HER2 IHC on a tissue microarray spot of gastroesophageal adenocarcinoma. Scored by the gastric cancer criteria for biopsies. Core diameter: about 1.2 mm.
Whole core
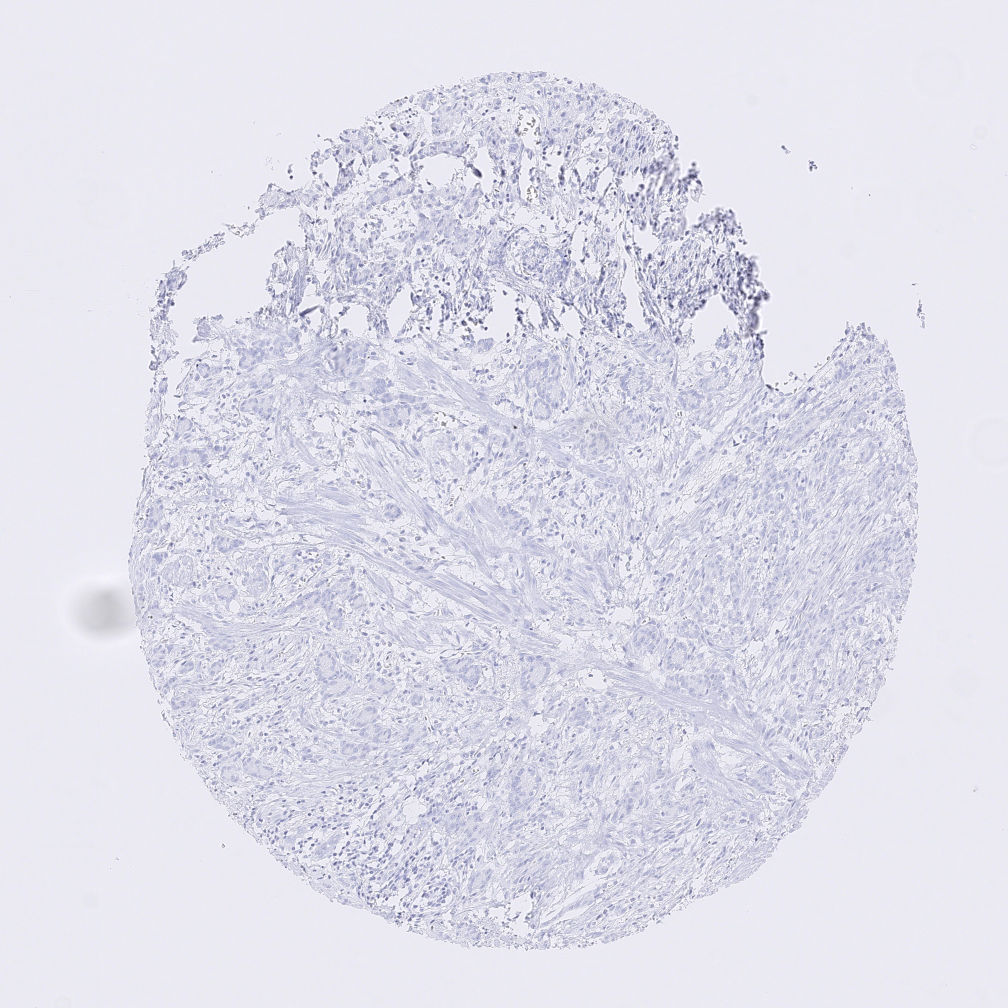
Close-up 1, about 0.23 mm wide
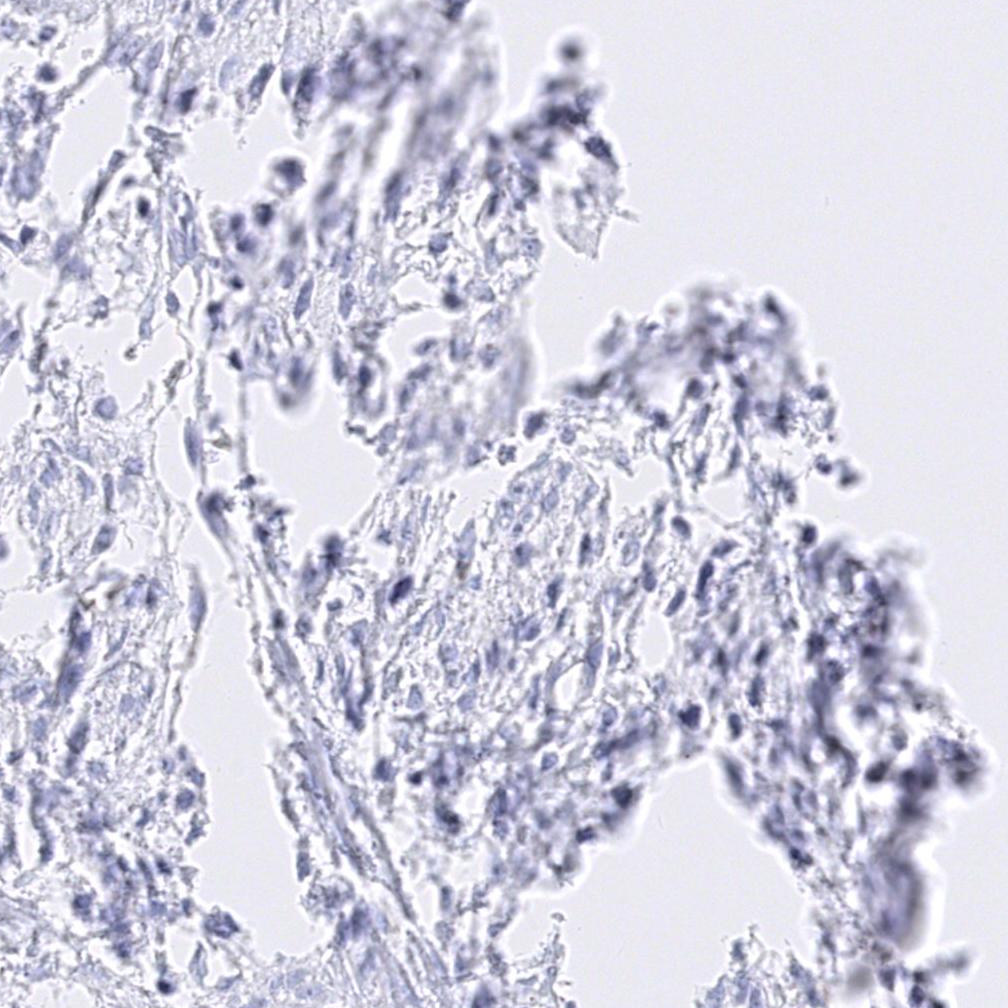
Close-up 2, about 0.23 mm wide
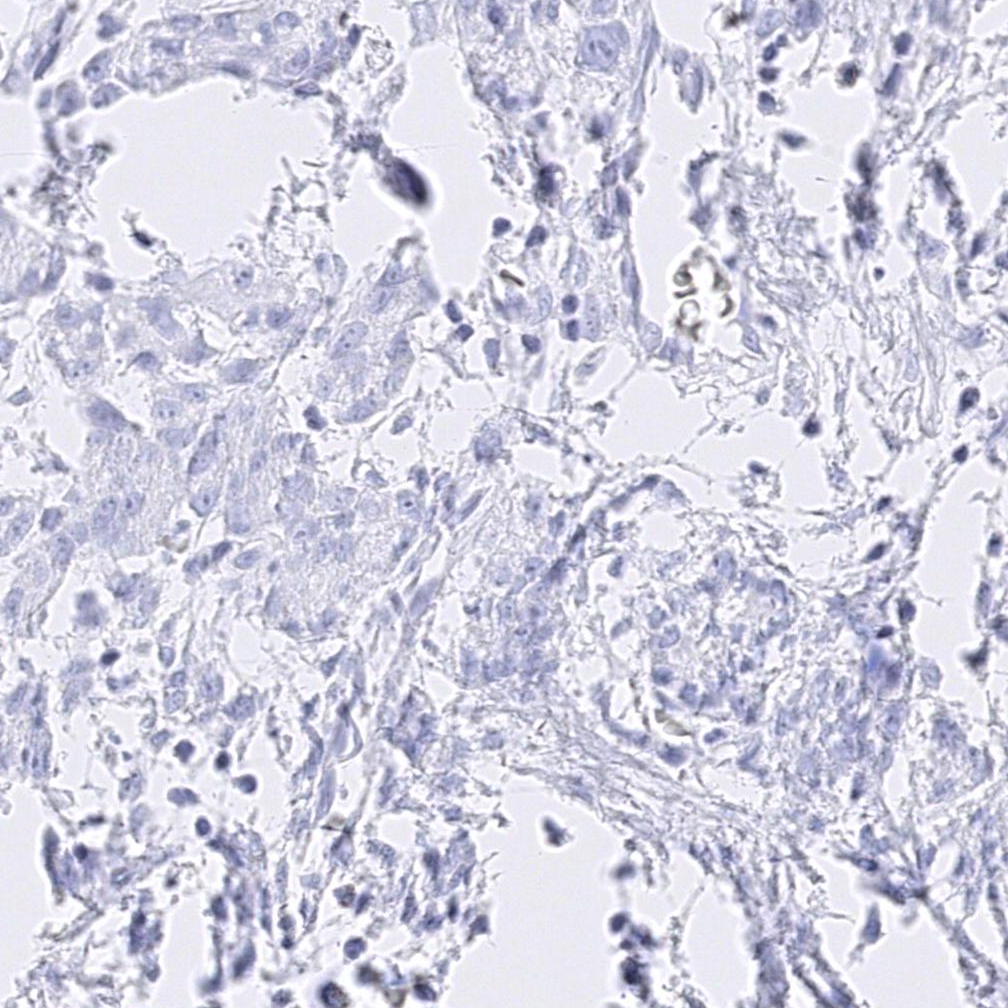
HER2 IHC score: 0, negative. This score means no group of 5 or more tumor cells with membrane staining.